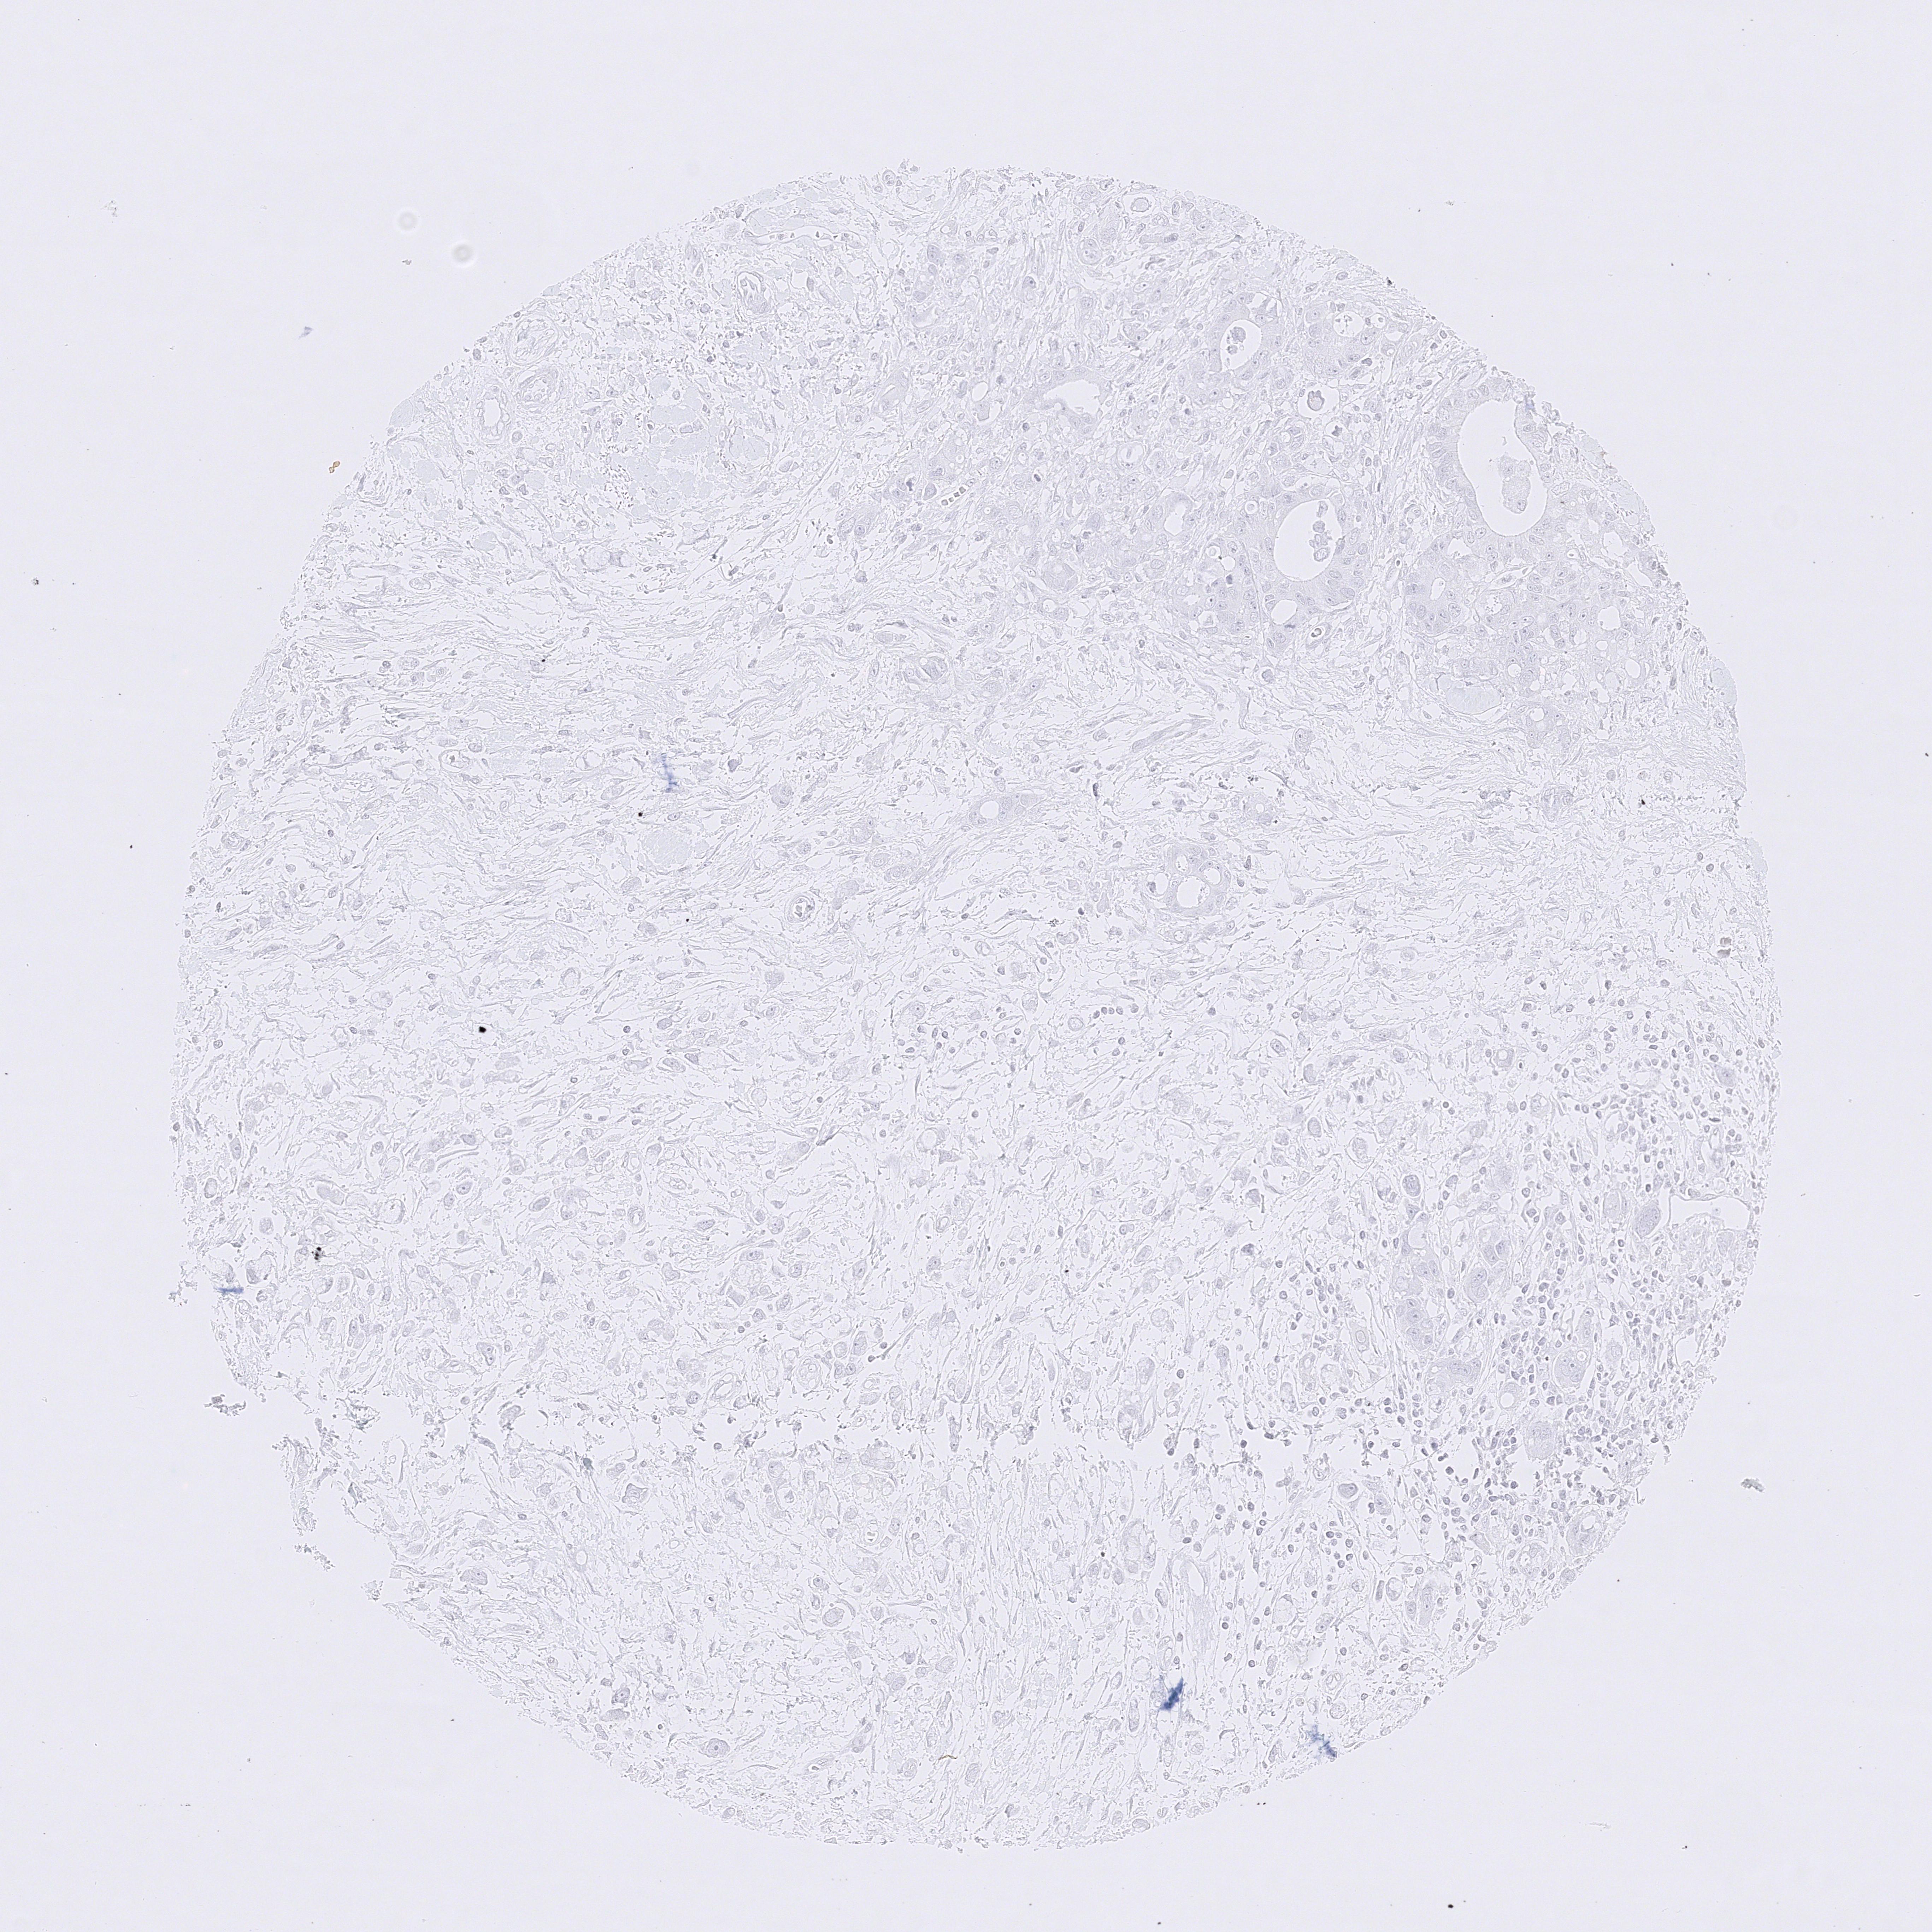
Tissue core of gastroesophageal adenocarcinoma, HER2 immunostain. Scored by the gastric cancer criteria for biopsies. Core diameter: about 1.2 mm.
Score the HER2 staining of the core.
IHC score: 0 (negative).